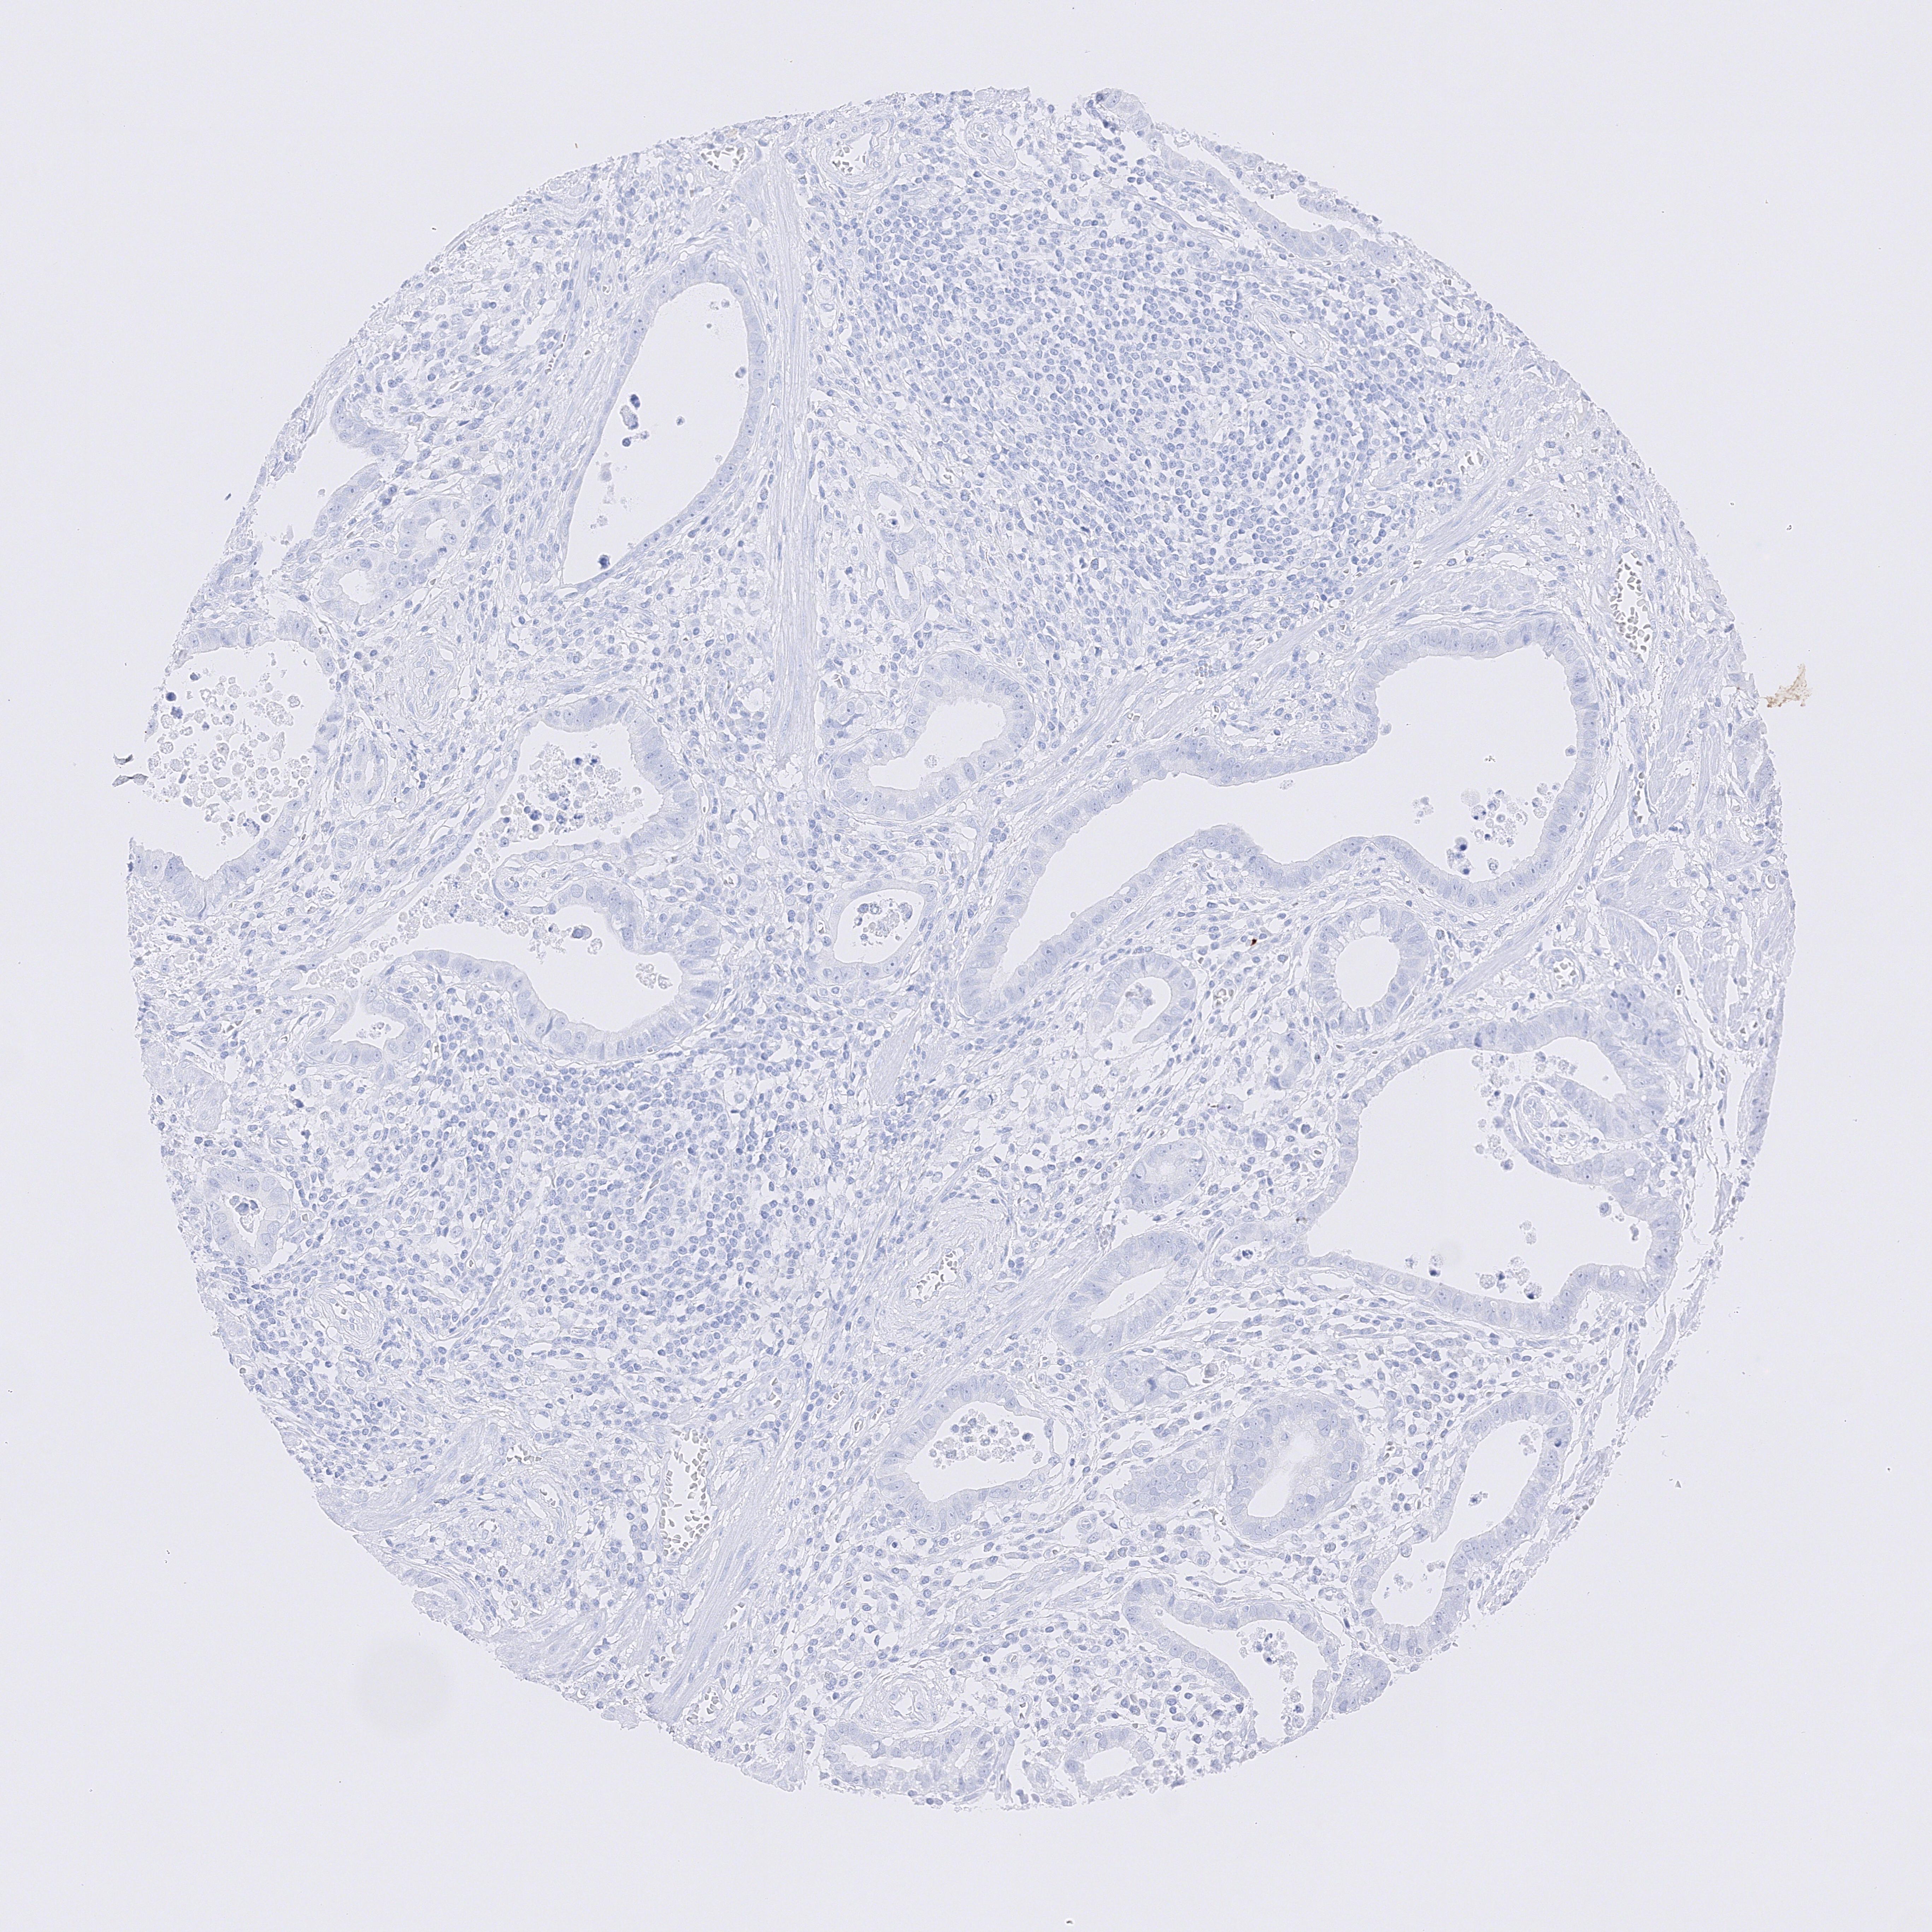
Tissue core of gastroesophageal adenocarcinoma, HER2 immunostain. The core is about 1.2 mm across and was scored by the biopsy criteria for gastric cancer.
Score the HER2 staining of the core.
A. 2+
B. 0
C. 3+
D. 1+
B. 0